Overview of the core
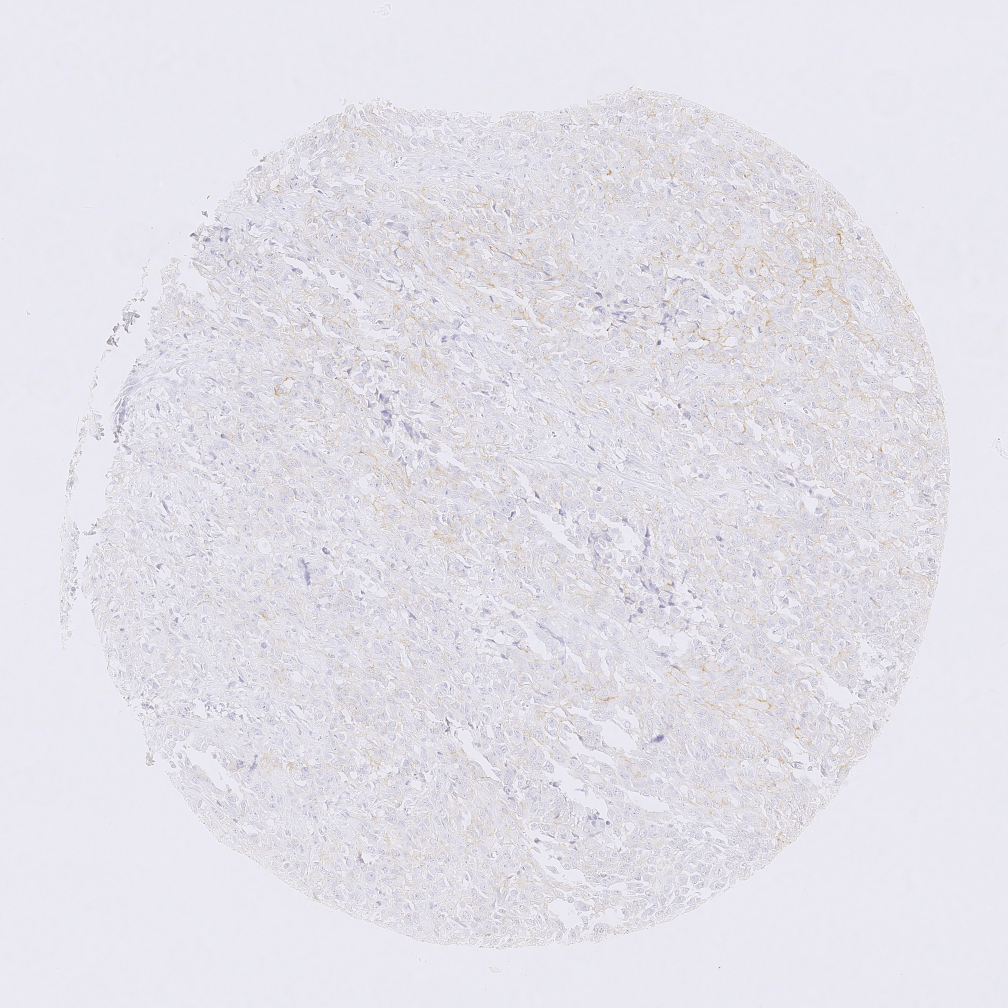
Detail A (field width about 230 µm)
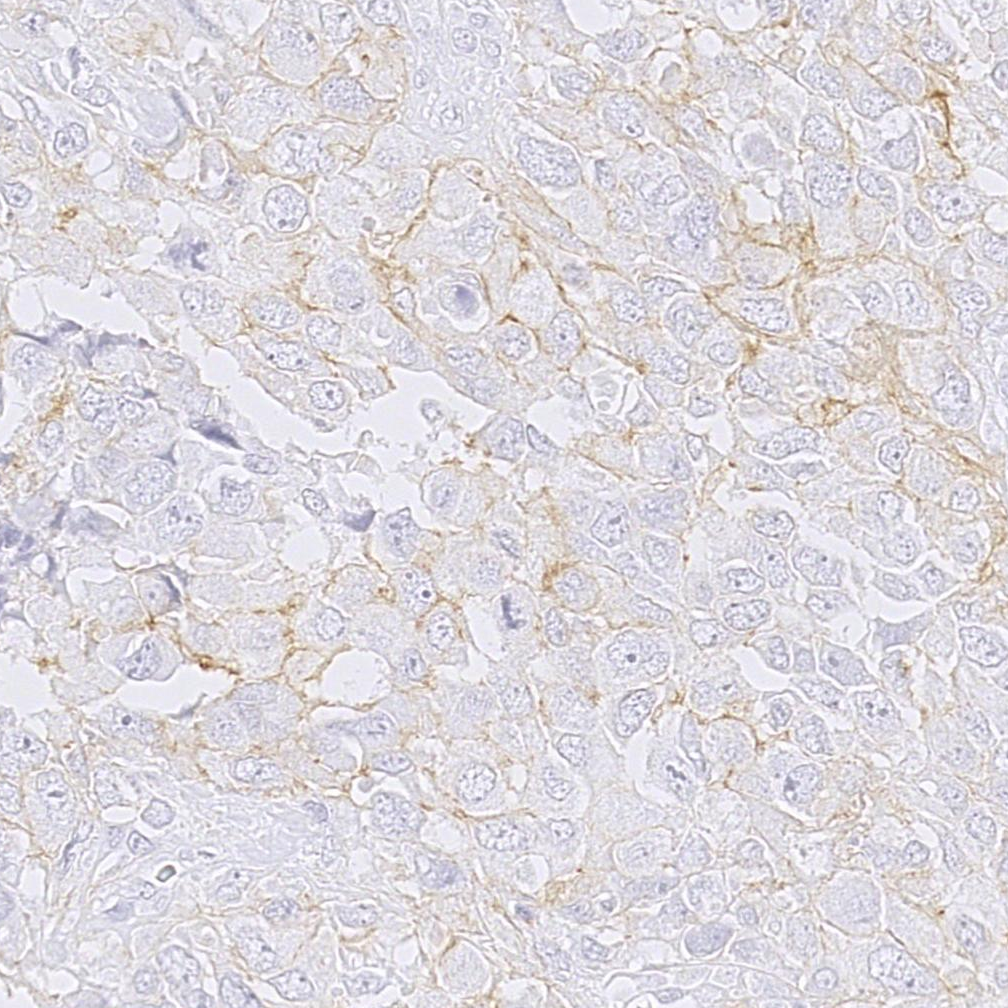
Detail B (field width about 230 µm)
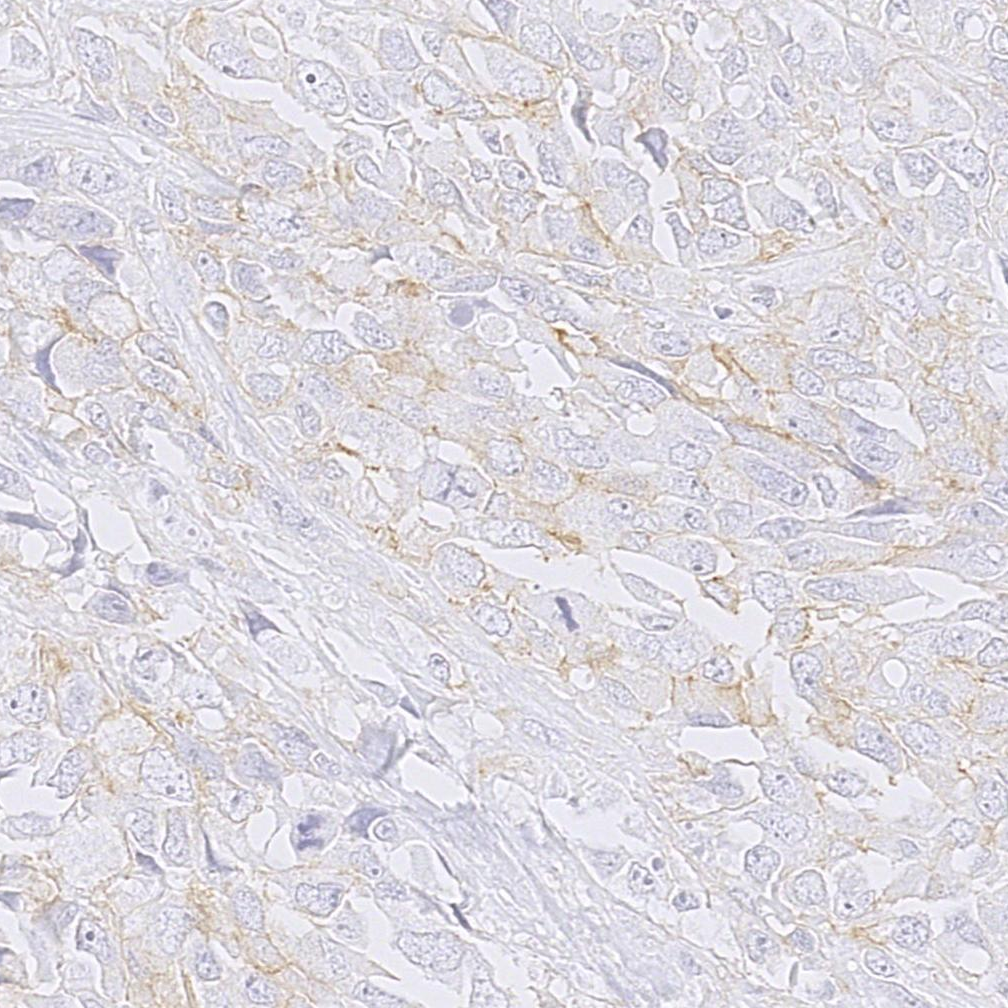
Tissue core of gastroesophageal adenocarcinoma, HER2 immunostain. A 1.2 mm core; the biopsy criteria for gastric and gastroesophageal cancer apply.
HER2 score: 0
Interpretation: negative